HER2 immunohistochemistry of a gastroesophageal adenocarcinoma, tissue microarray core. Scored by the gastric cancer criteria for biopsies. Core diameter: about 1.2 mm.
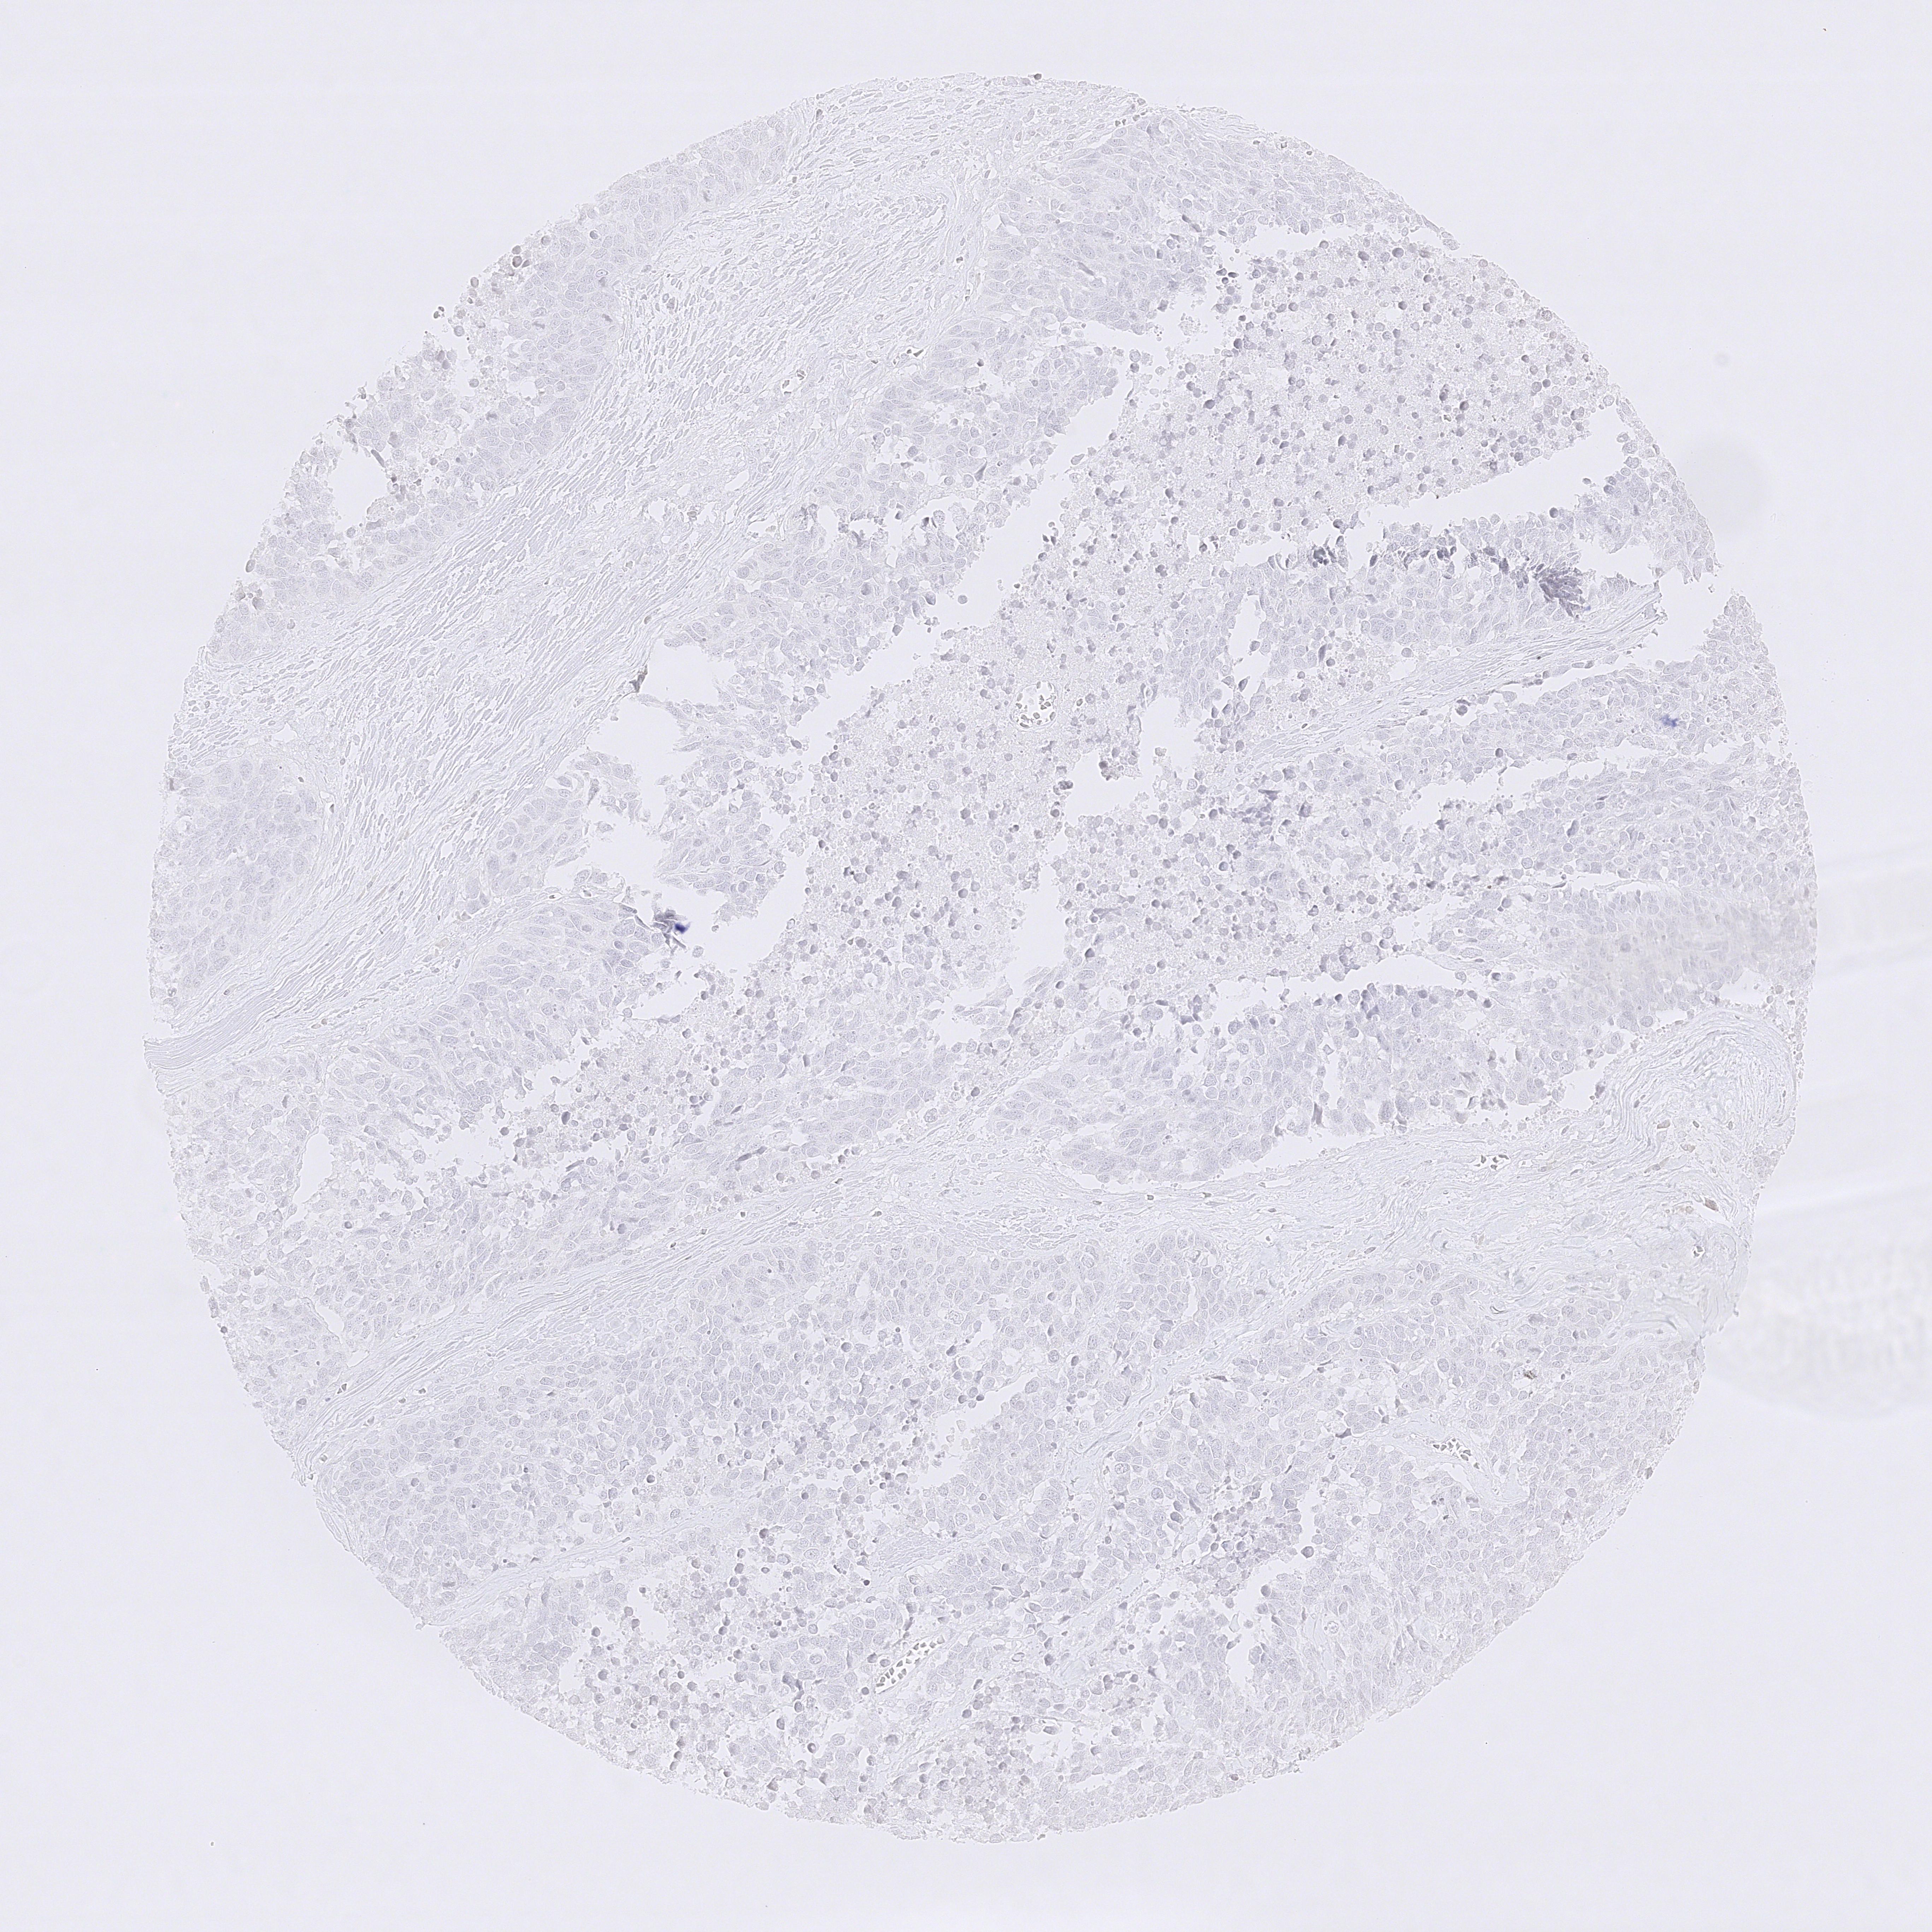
IHC score: 0
Interpretation: negative